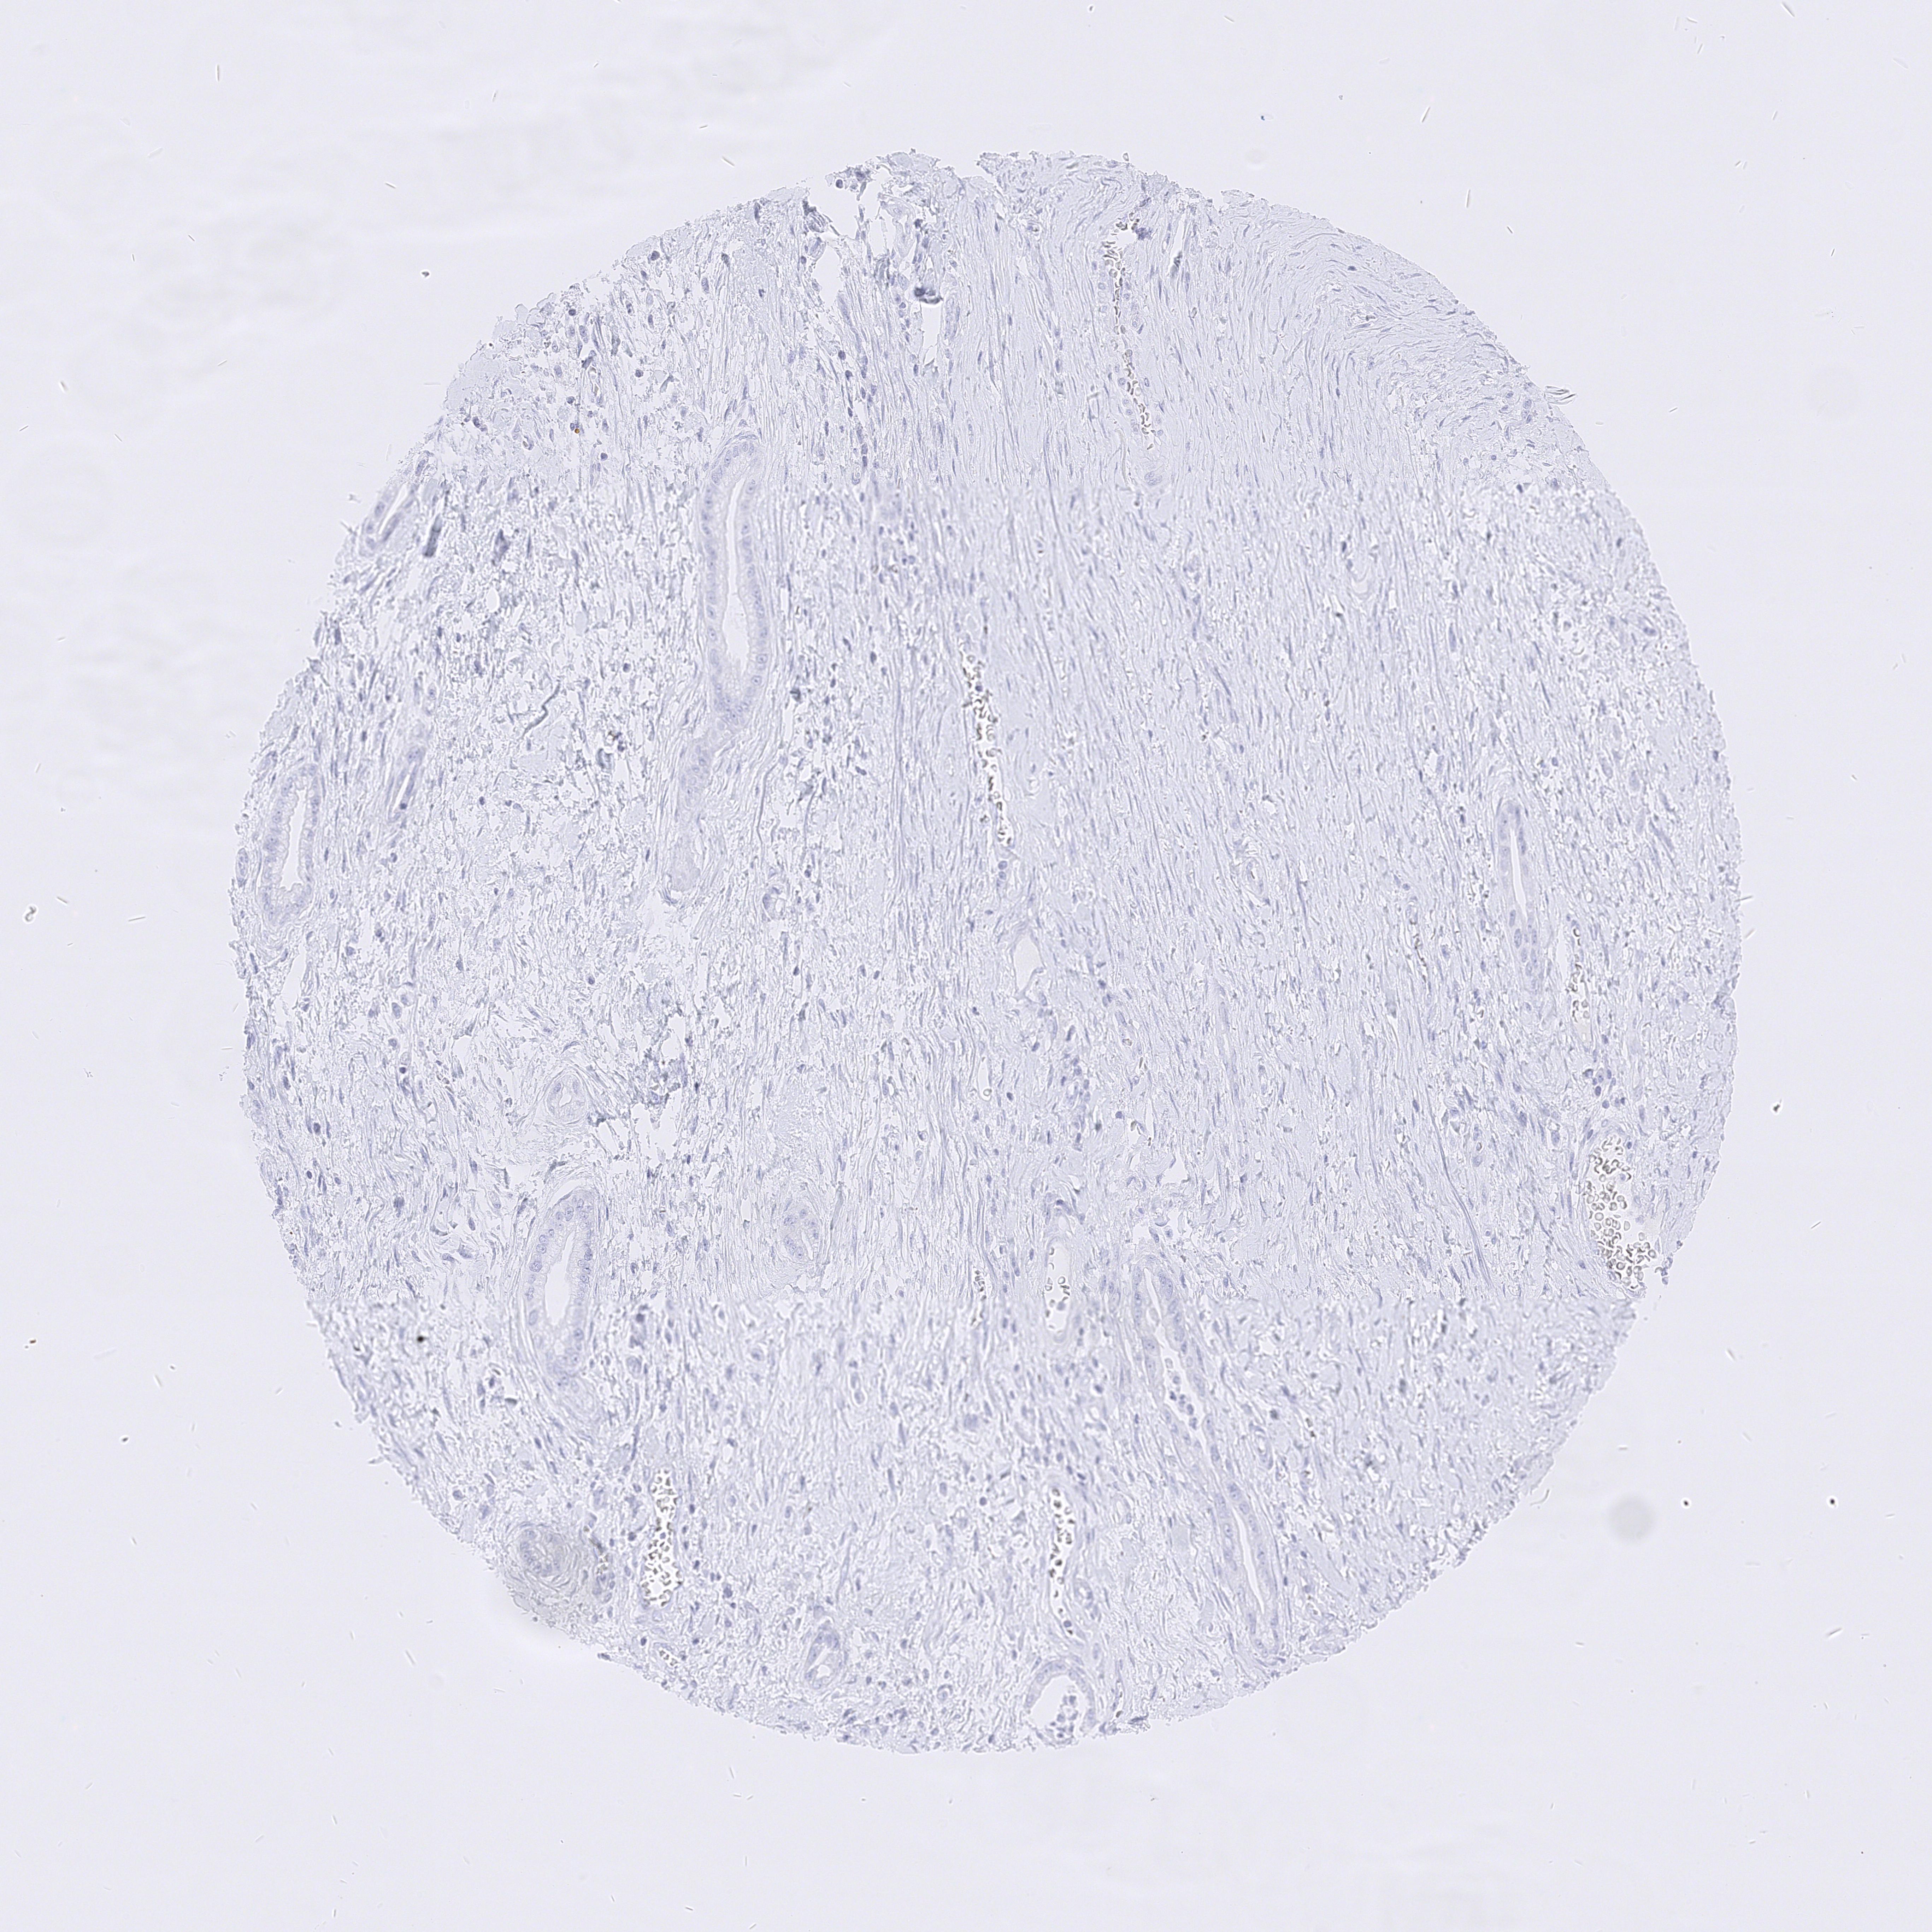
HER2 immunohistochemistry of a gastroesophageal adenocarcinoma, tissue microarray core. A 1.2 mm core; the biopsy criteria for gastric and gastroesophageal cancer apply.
{"her2_ihc_score": "0", "interpretation": "negative"}